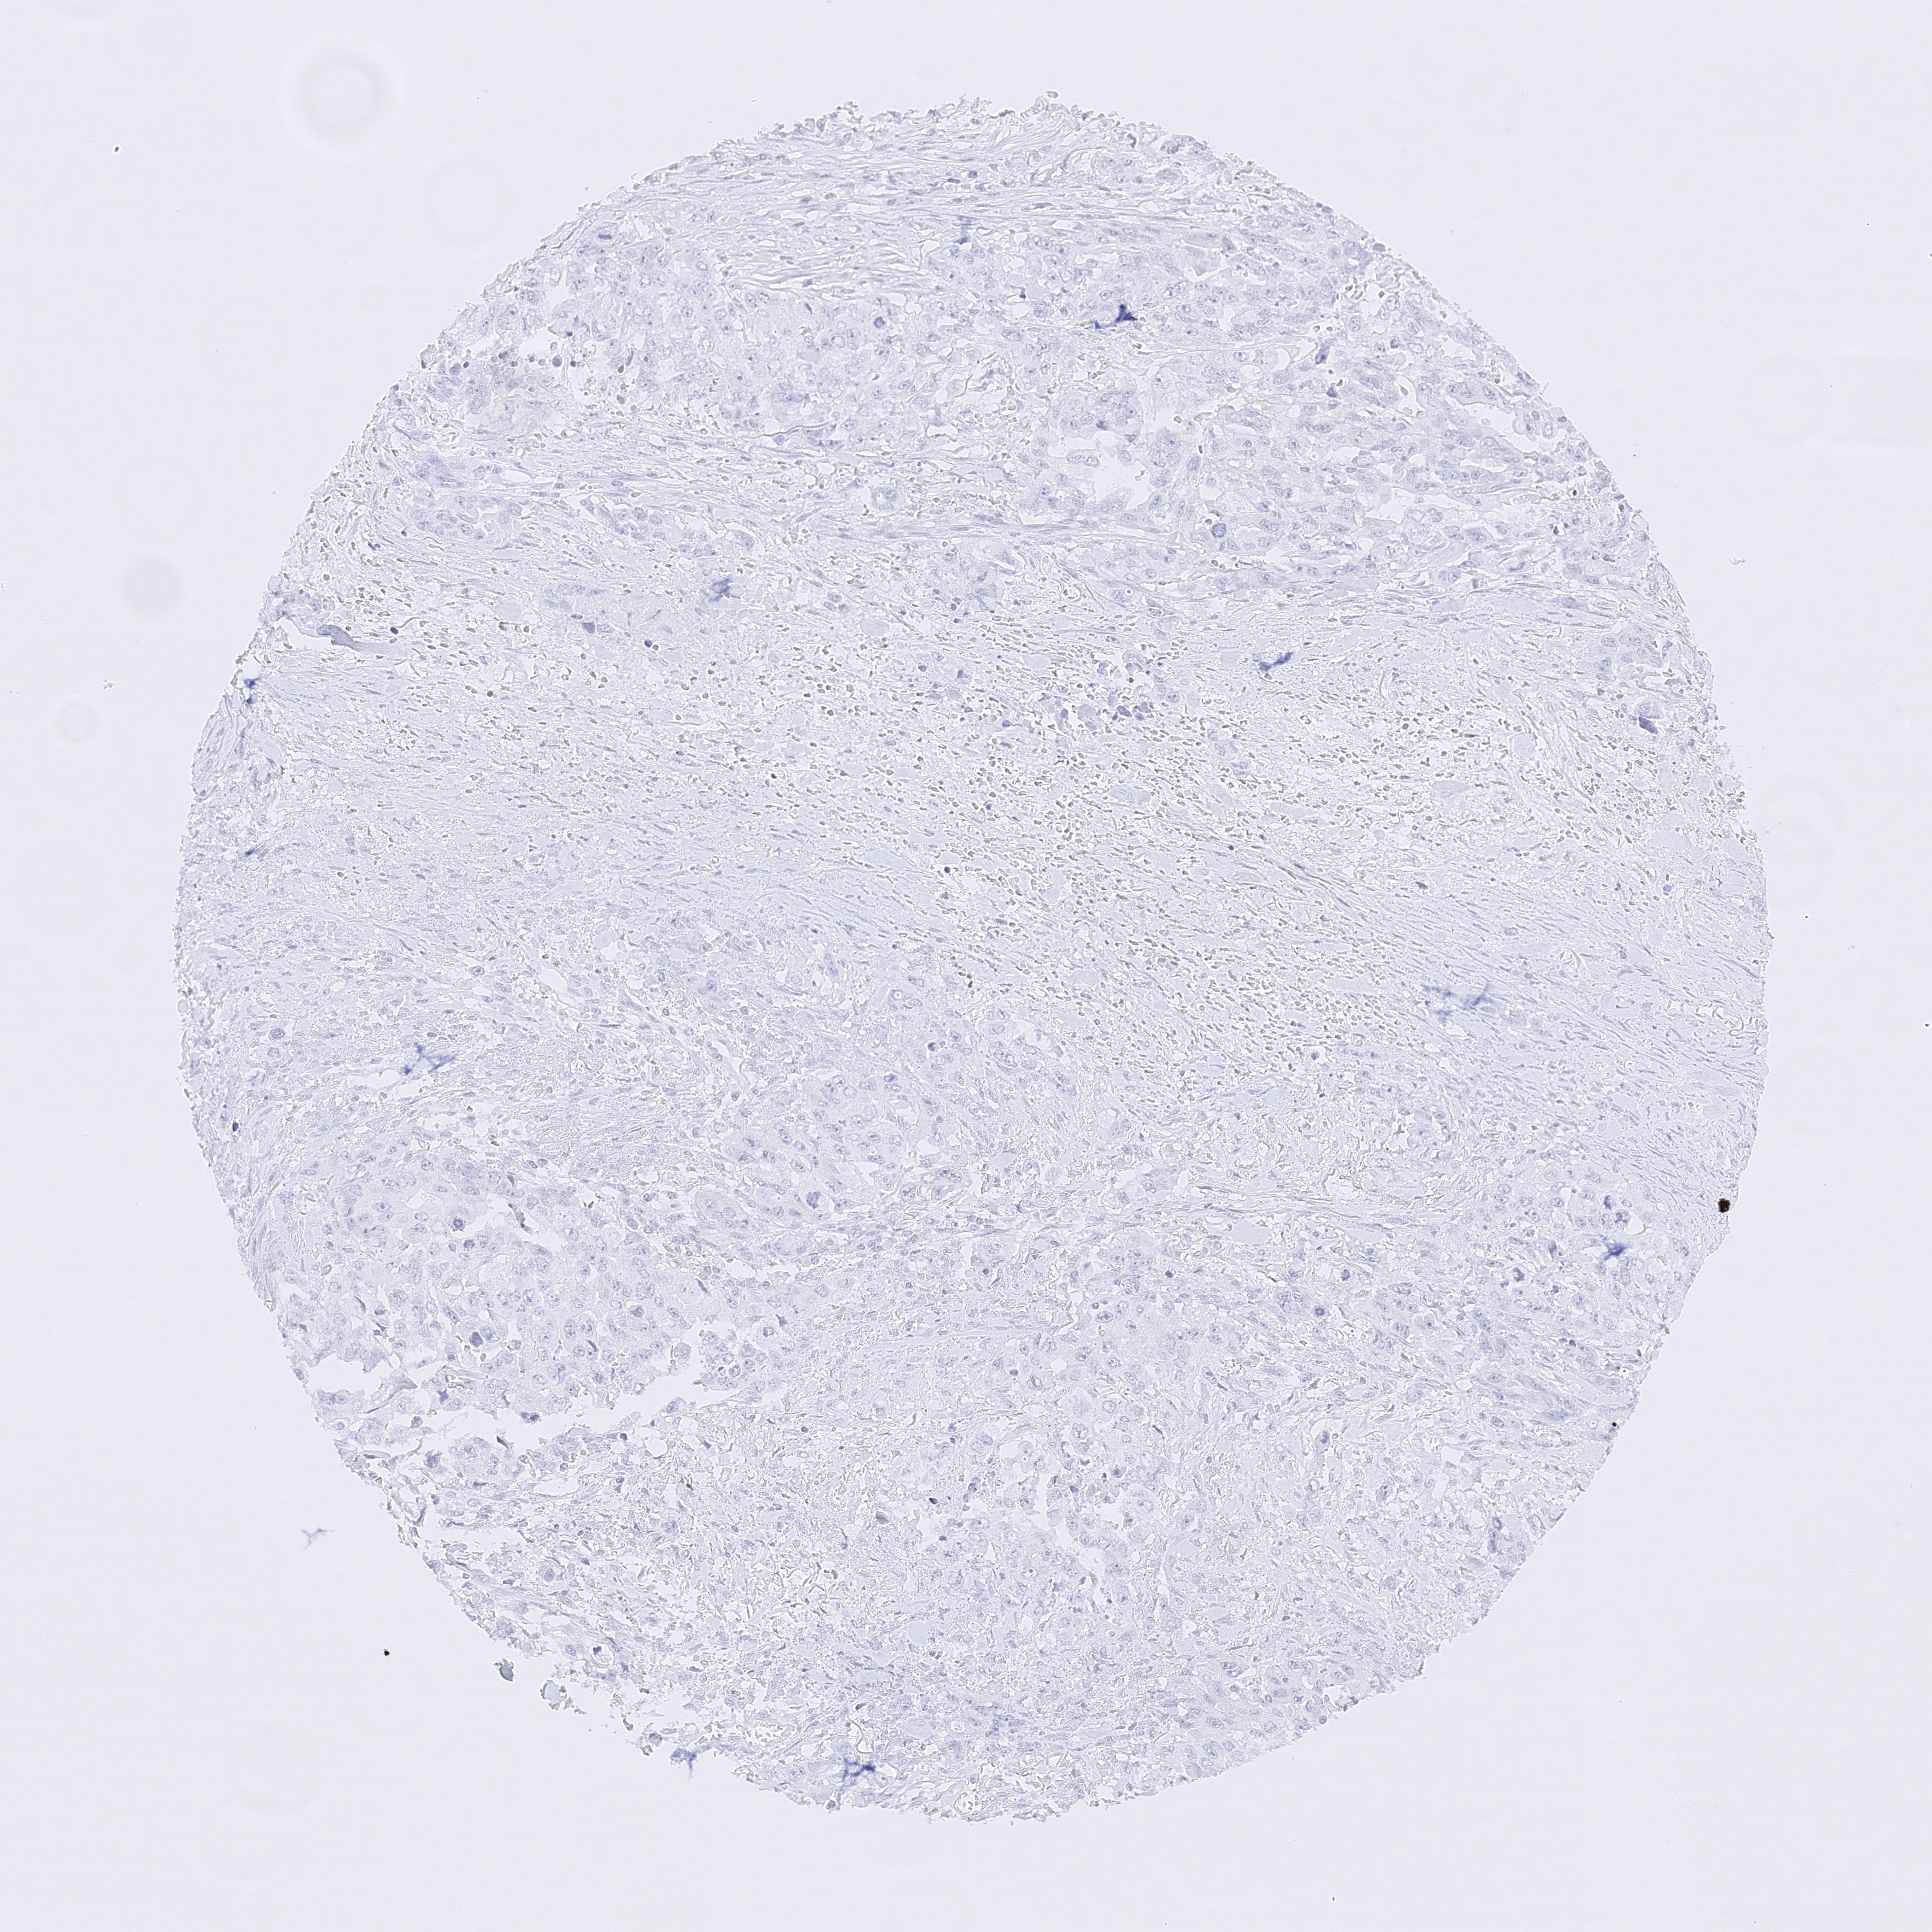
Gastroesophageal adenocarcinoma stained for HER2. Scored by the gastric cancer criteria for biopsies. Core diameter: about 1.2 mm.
IHC score 0, defined as no membrane staining, or staining in fewer than 5 tumor cells. The result is negative.